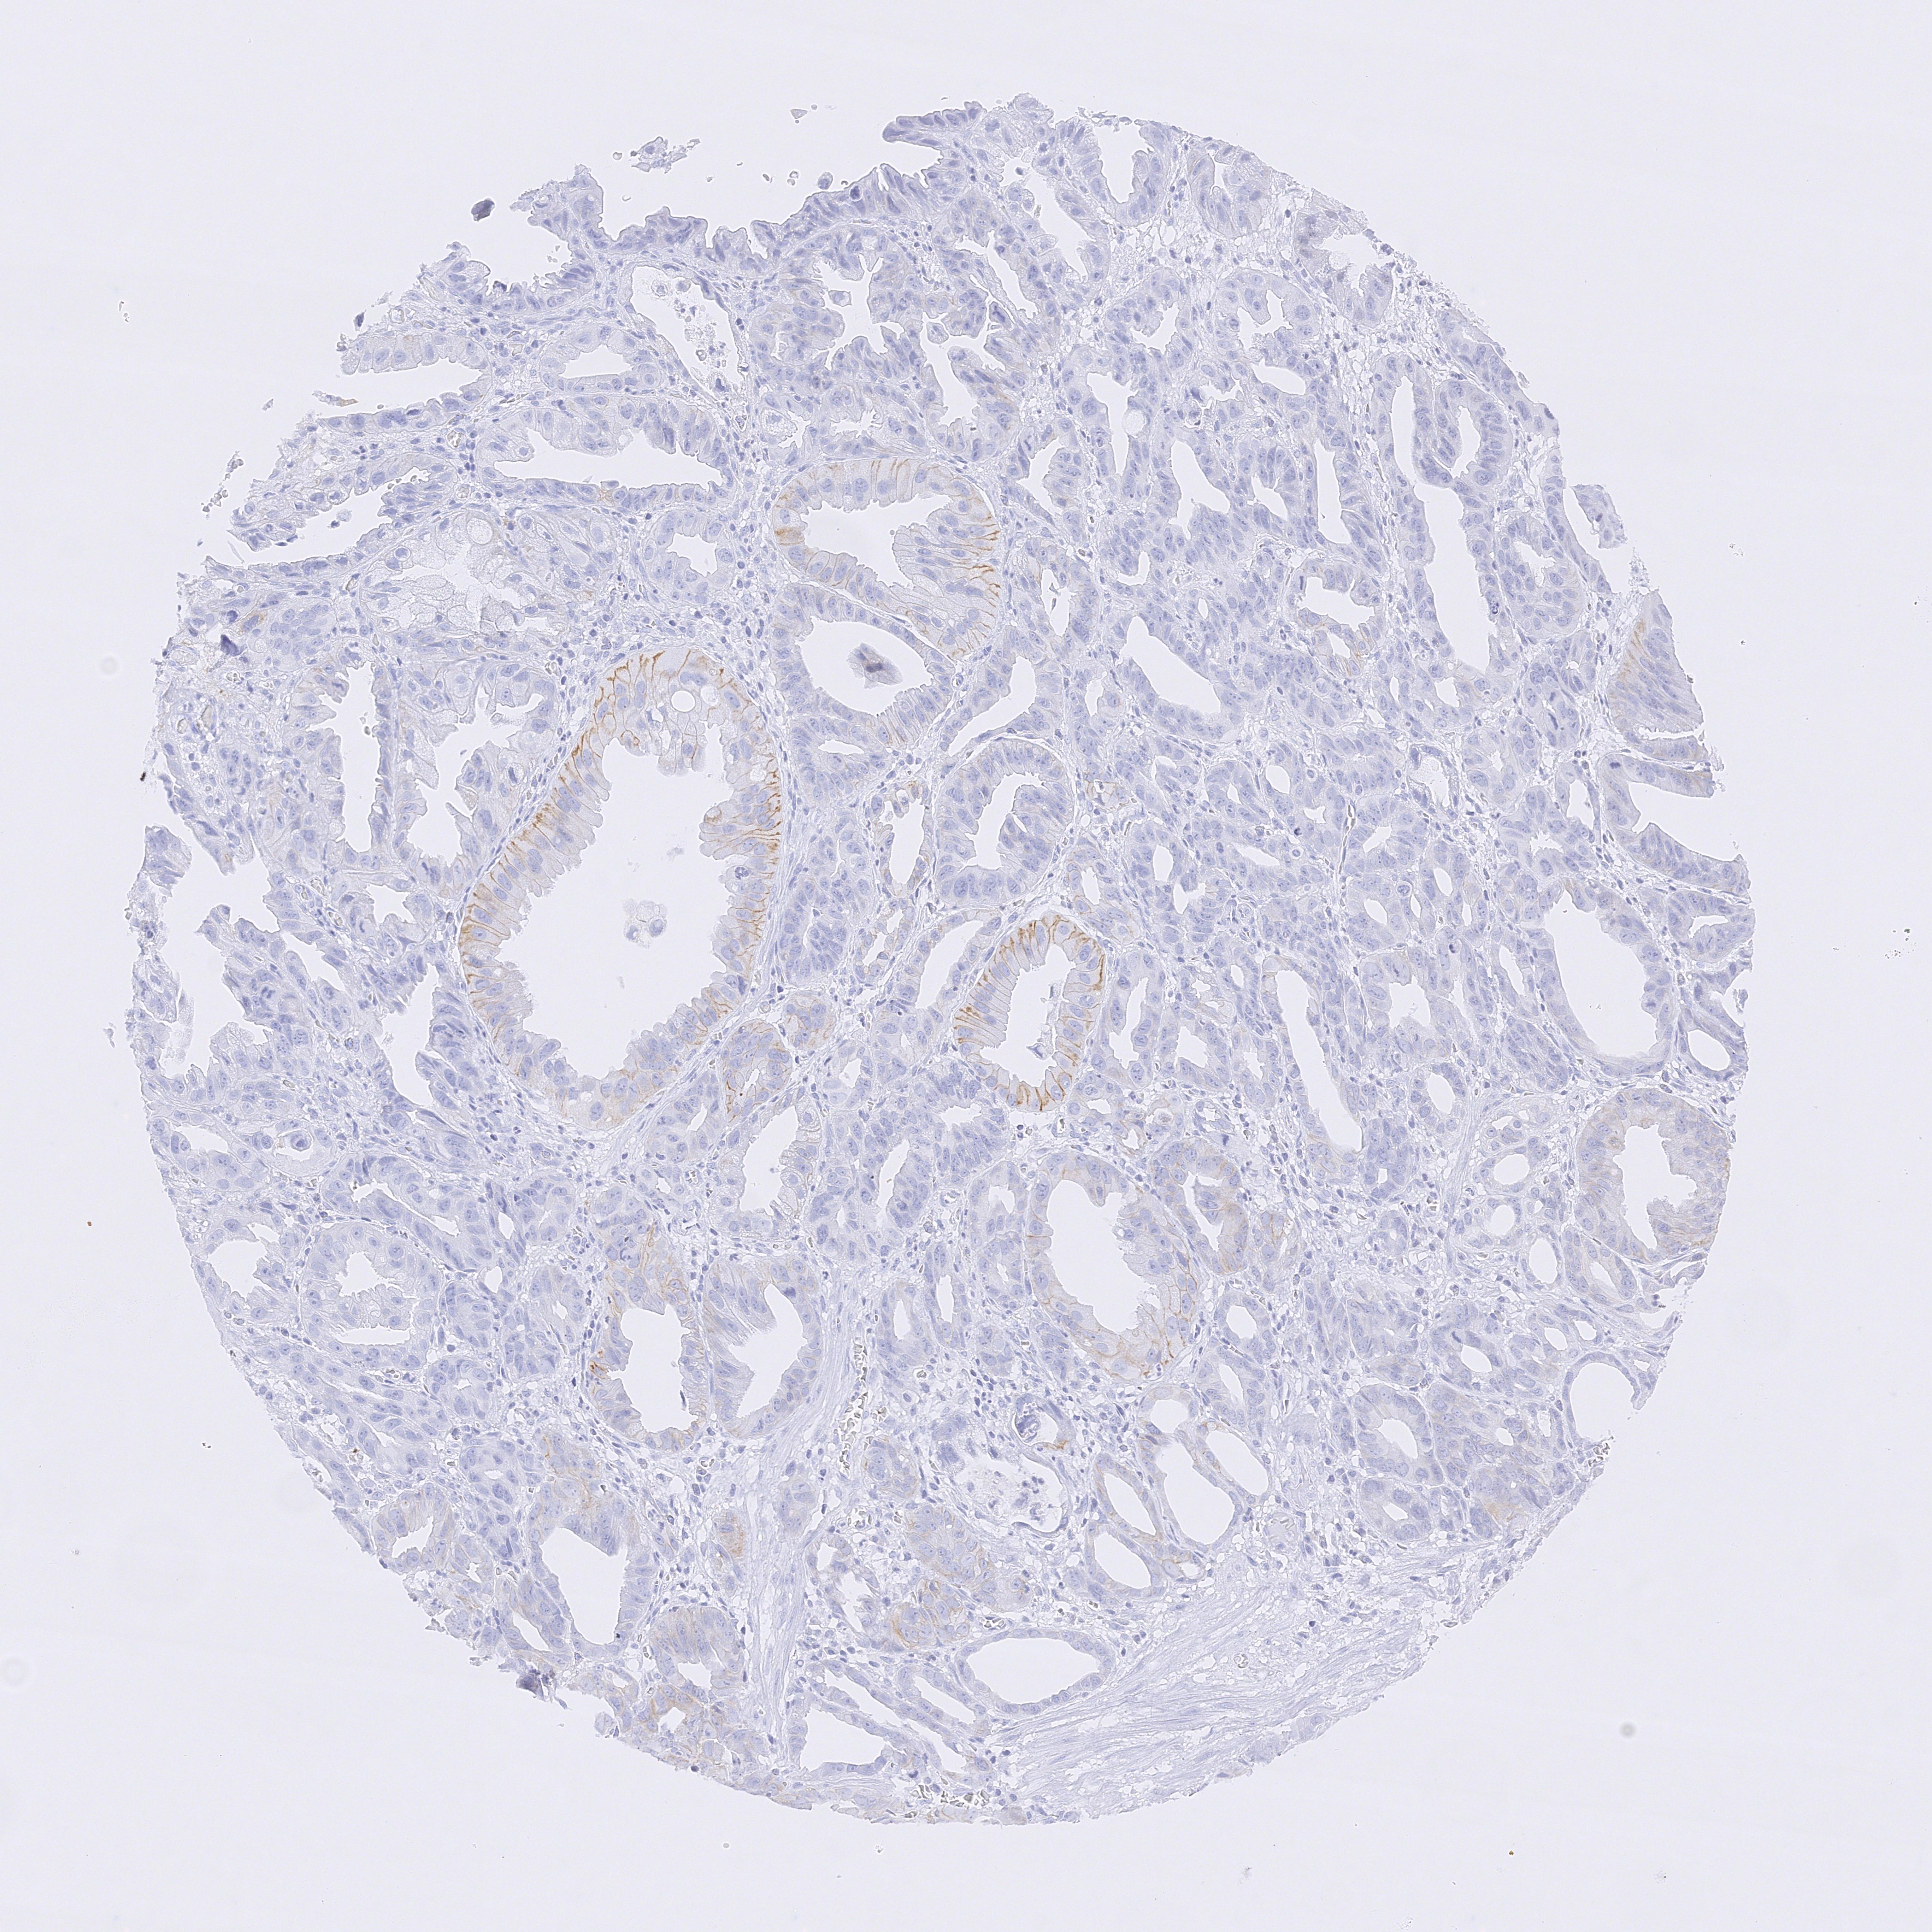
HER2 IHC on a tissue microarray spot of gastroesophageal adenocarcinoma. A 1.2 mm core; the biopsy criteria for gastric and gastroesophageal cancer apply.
HER2 score: 1+
Interpretation: negative